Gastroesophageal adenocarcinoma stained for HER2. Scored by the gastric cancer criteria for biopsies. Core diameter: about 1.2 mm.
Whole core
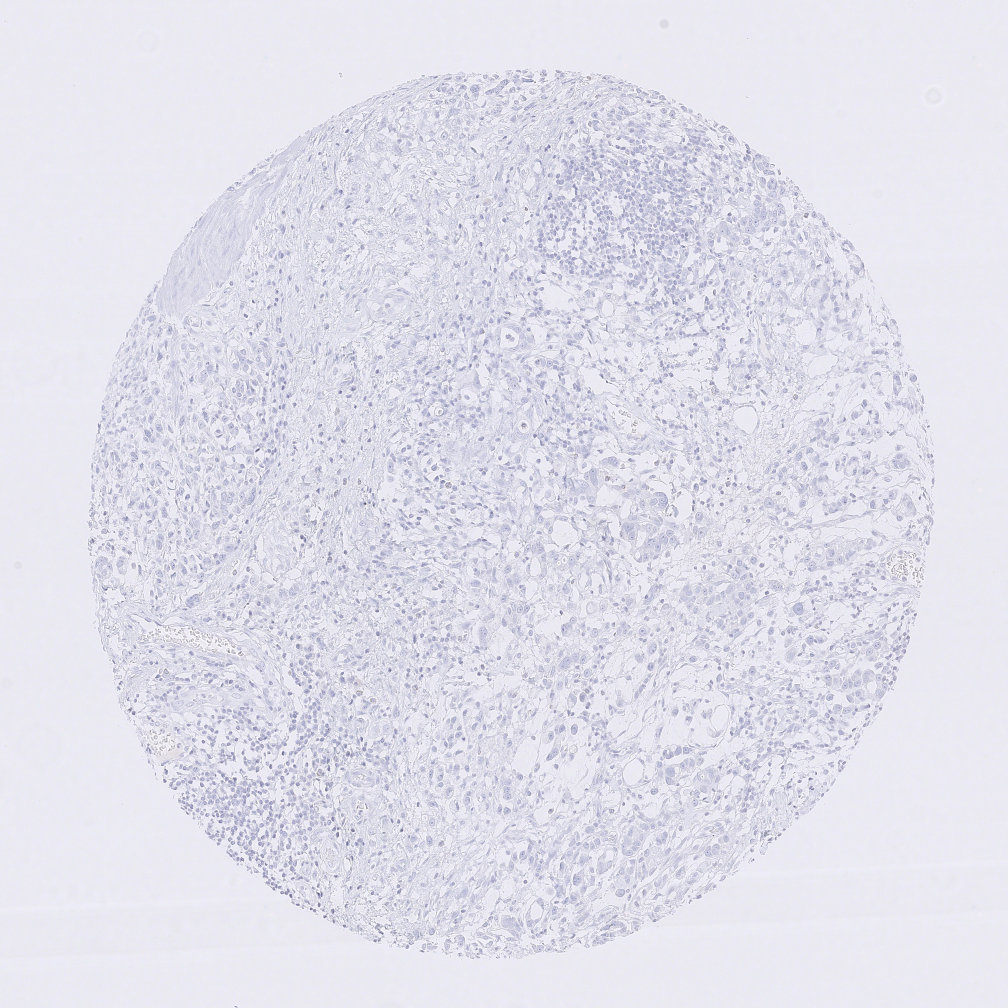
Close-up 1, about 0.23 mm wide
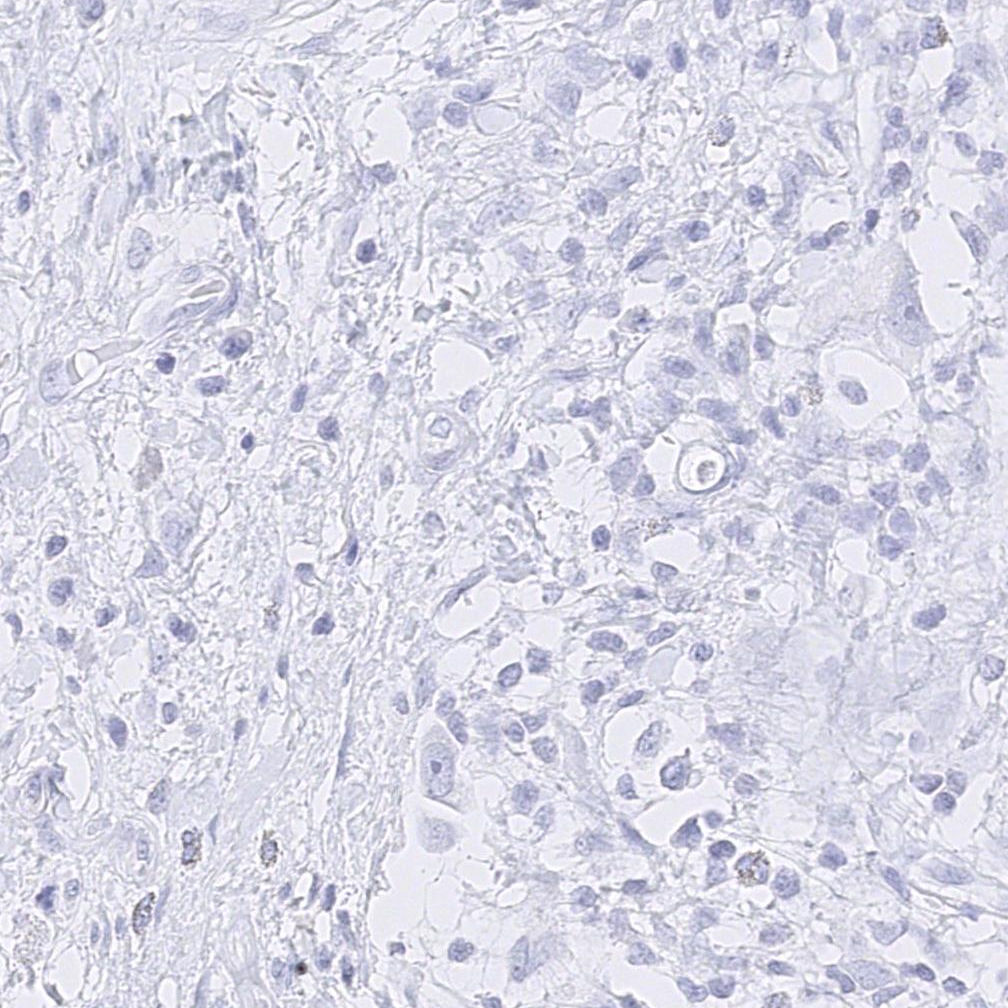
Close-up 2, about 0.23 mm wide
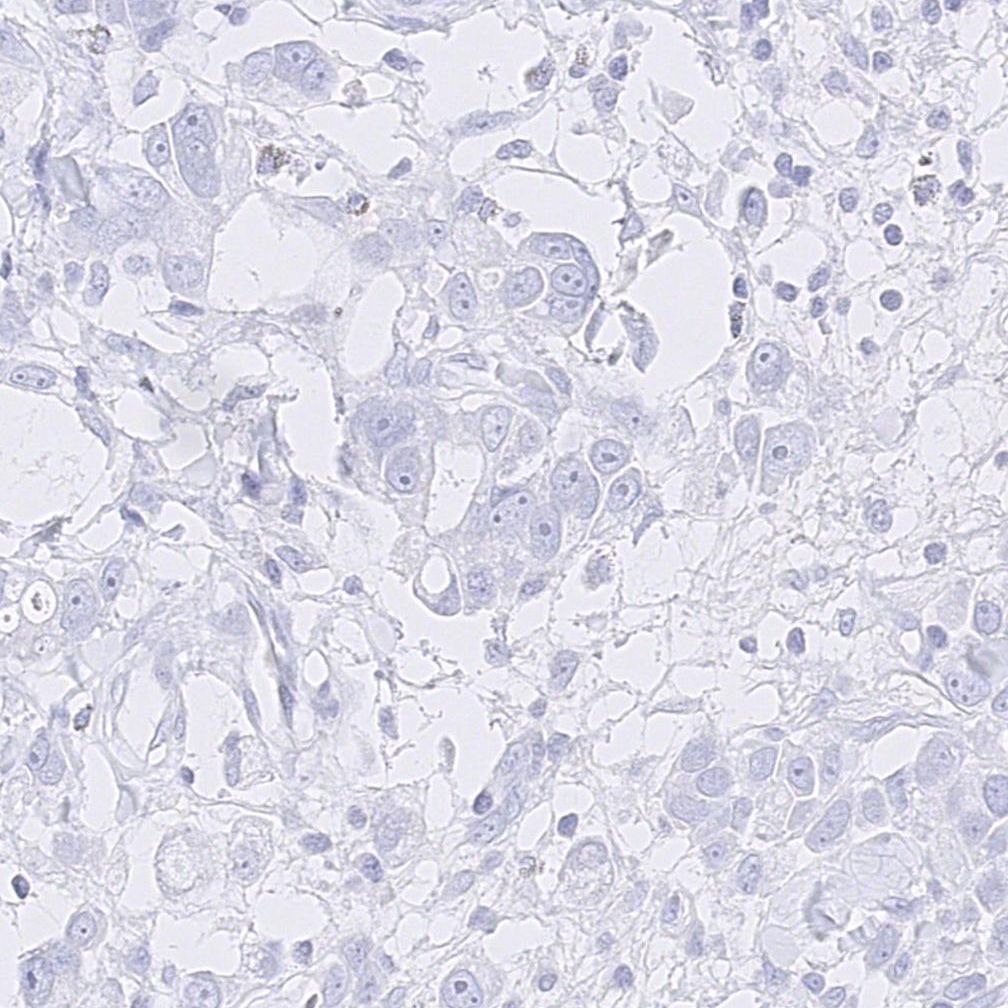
{"her2_ihc_score": "0", "interpretation": "negative"}